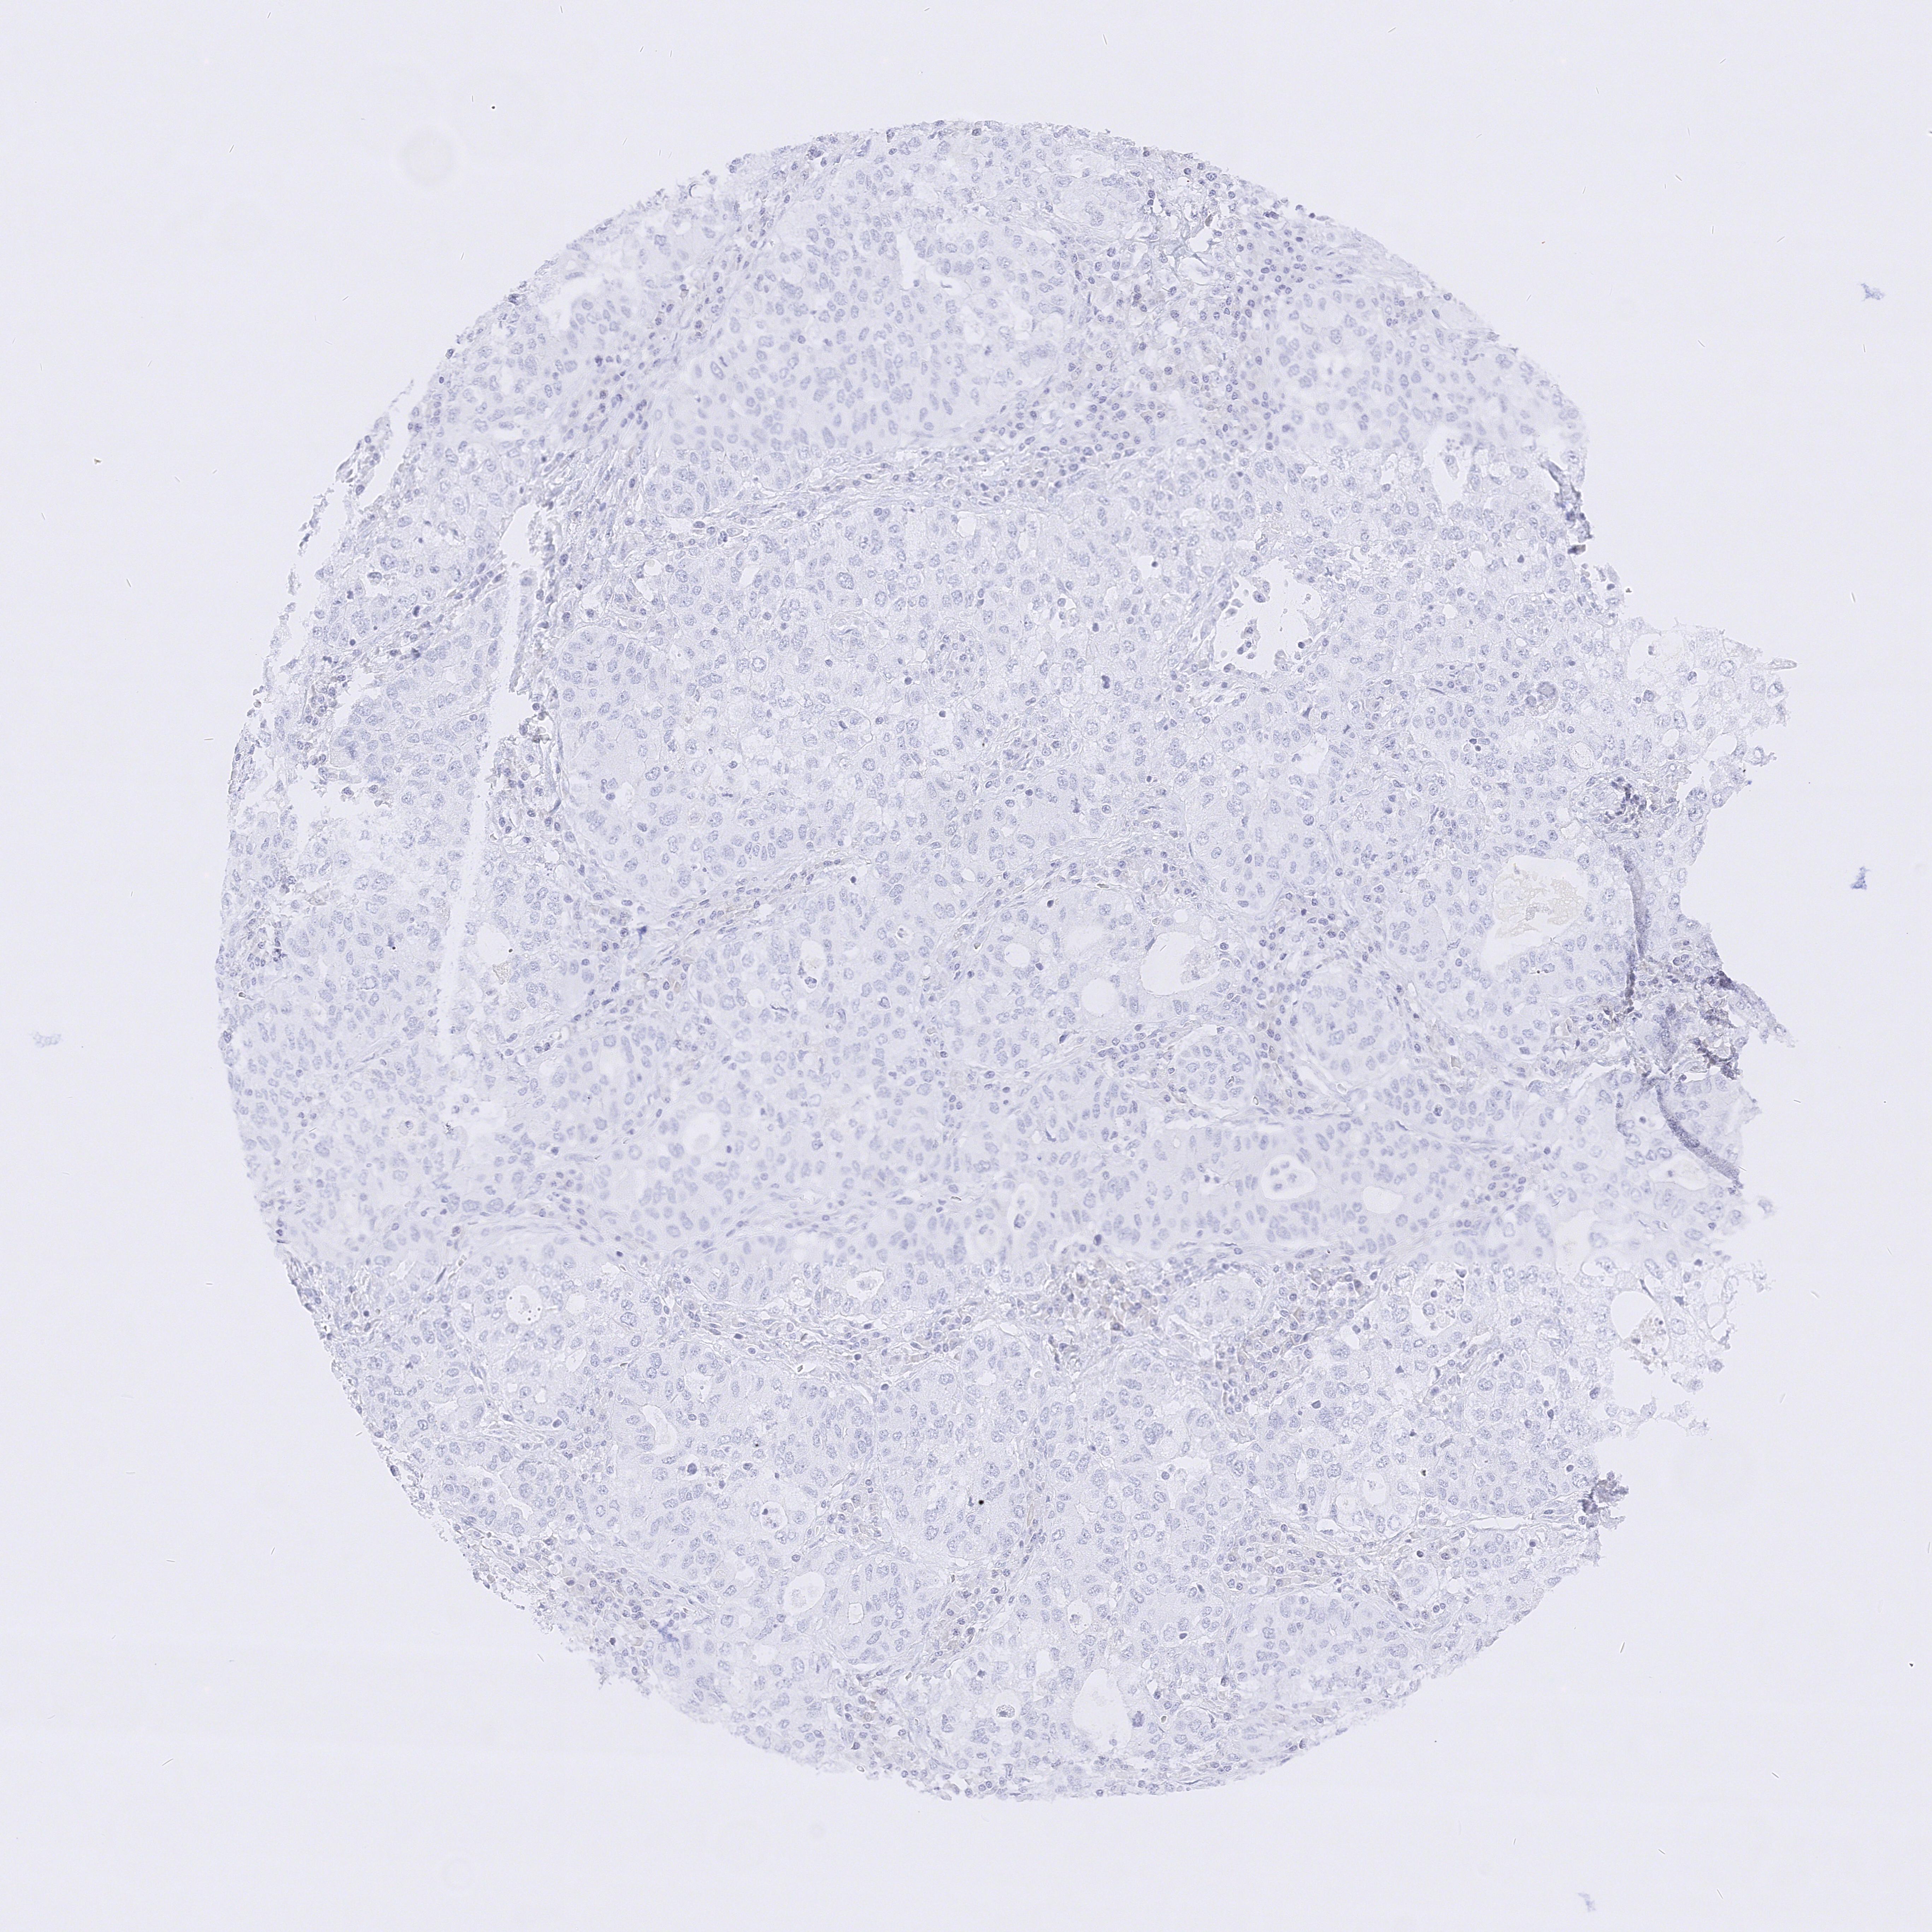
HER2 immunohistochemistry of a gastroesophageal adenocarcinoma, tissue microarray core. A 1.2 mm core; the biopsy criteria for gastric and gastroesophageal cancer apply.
IHC score: 0
Interpretation: negative